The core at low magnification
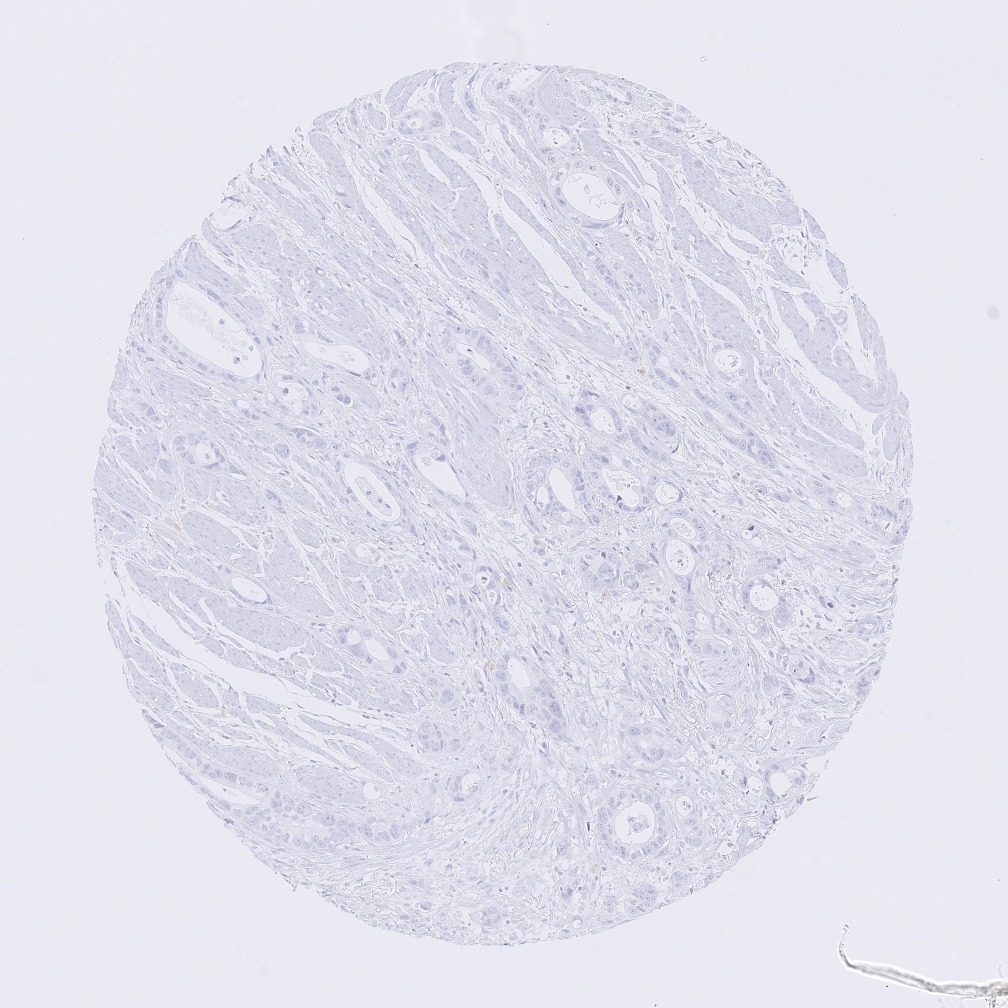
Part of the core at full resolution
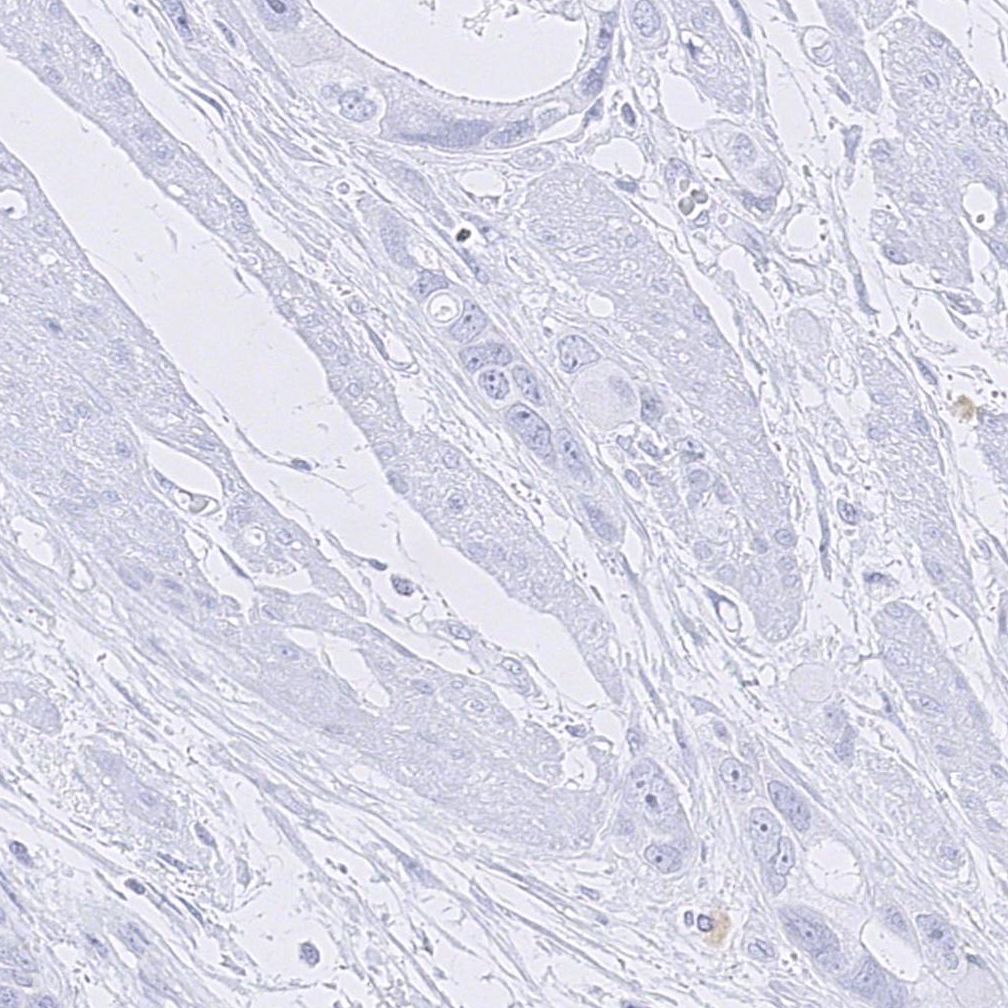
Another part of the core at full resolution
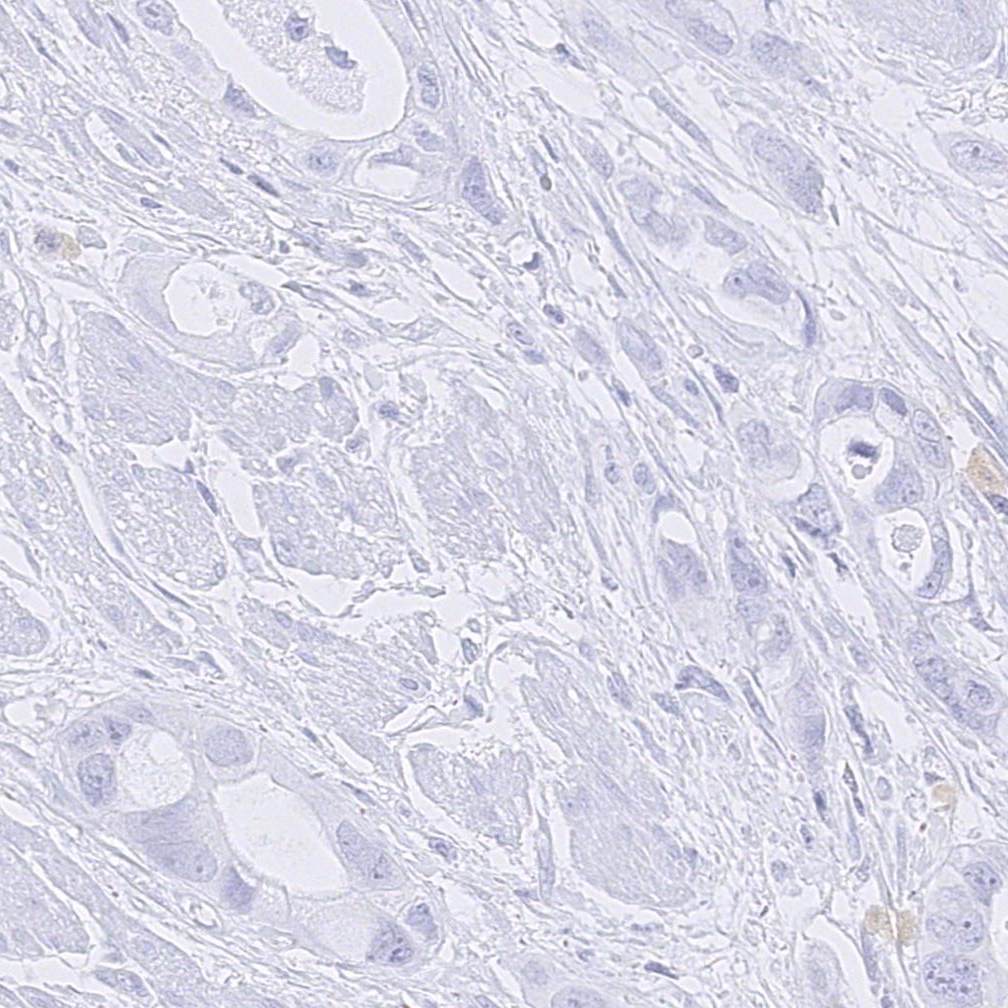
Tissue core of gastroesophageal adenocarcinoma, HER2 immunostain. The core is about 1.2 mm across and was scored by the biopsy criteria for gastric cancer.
IHC score: 0
Interpretation: negative